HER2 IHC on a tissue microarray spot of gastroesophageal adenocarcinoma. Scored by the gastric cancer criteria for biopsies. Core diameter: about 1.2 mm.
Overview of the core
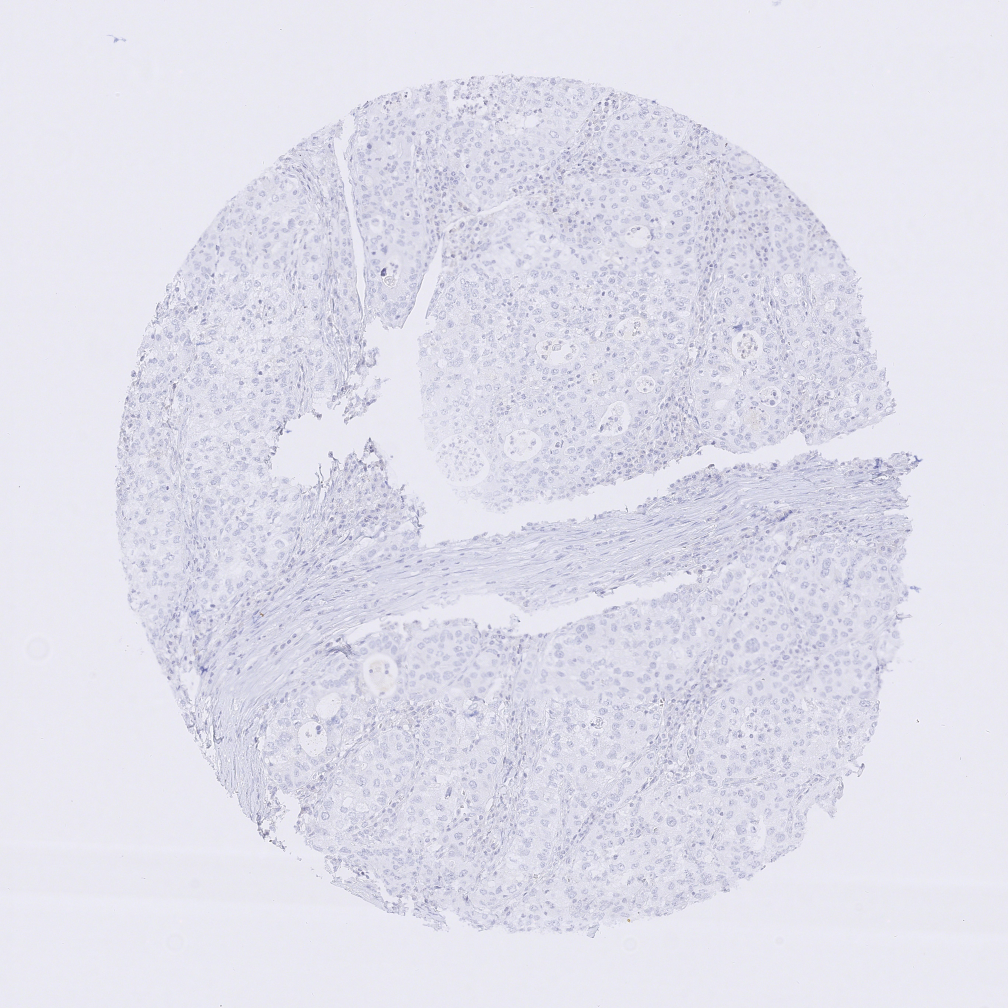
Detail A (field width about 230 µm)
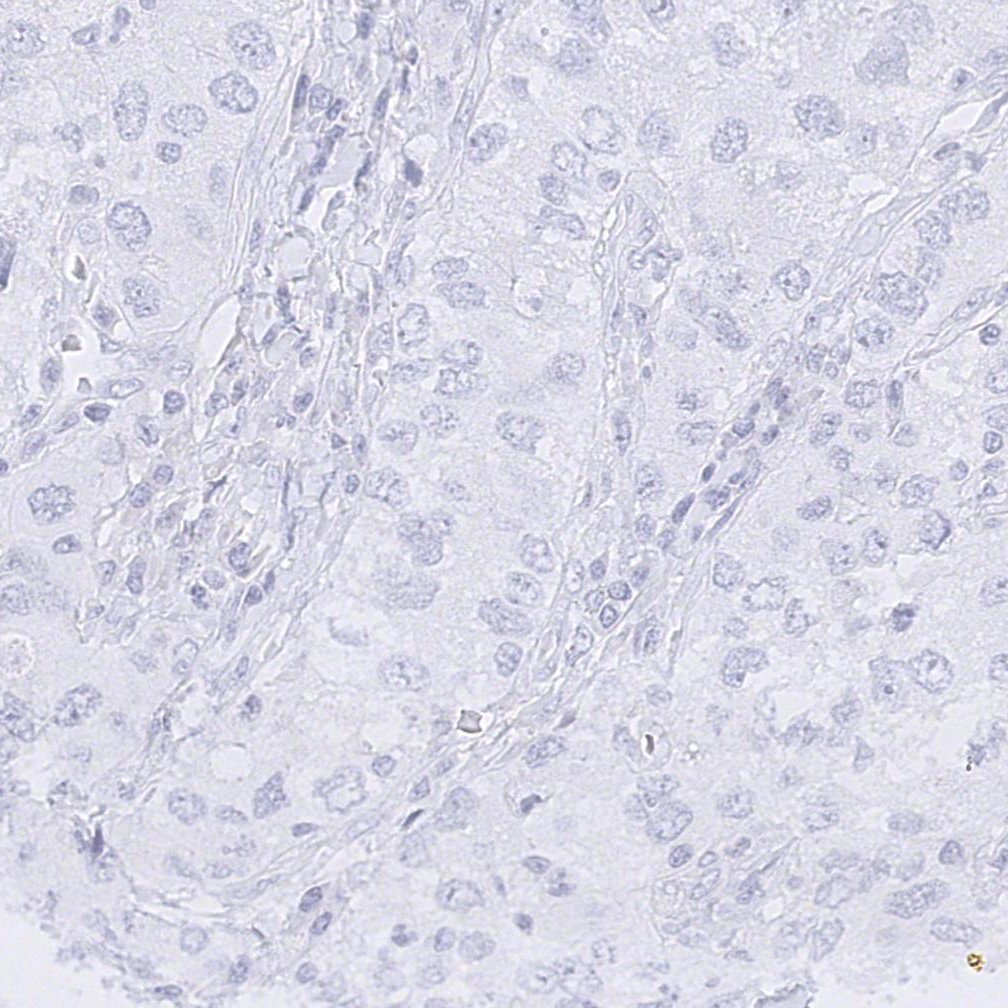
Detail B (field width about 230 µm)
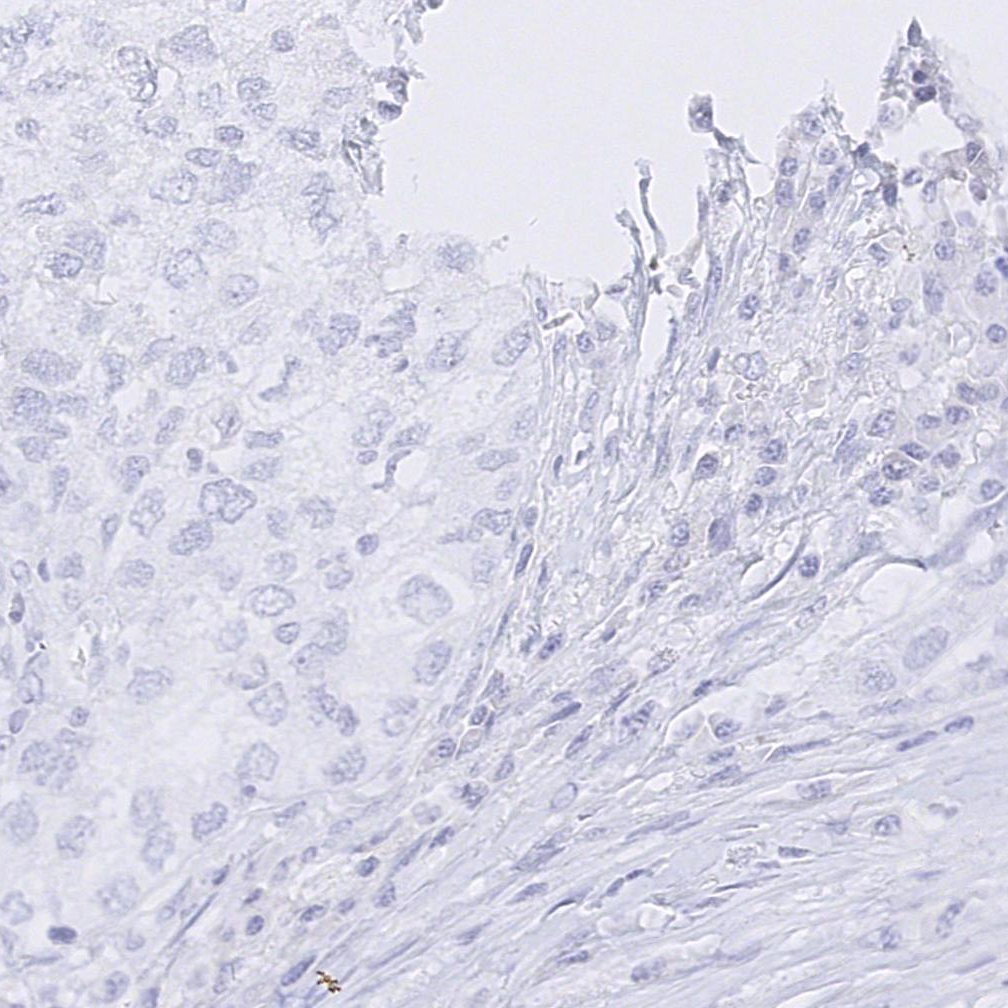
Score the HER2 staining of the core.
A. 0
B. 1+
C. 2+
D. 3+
A. 0